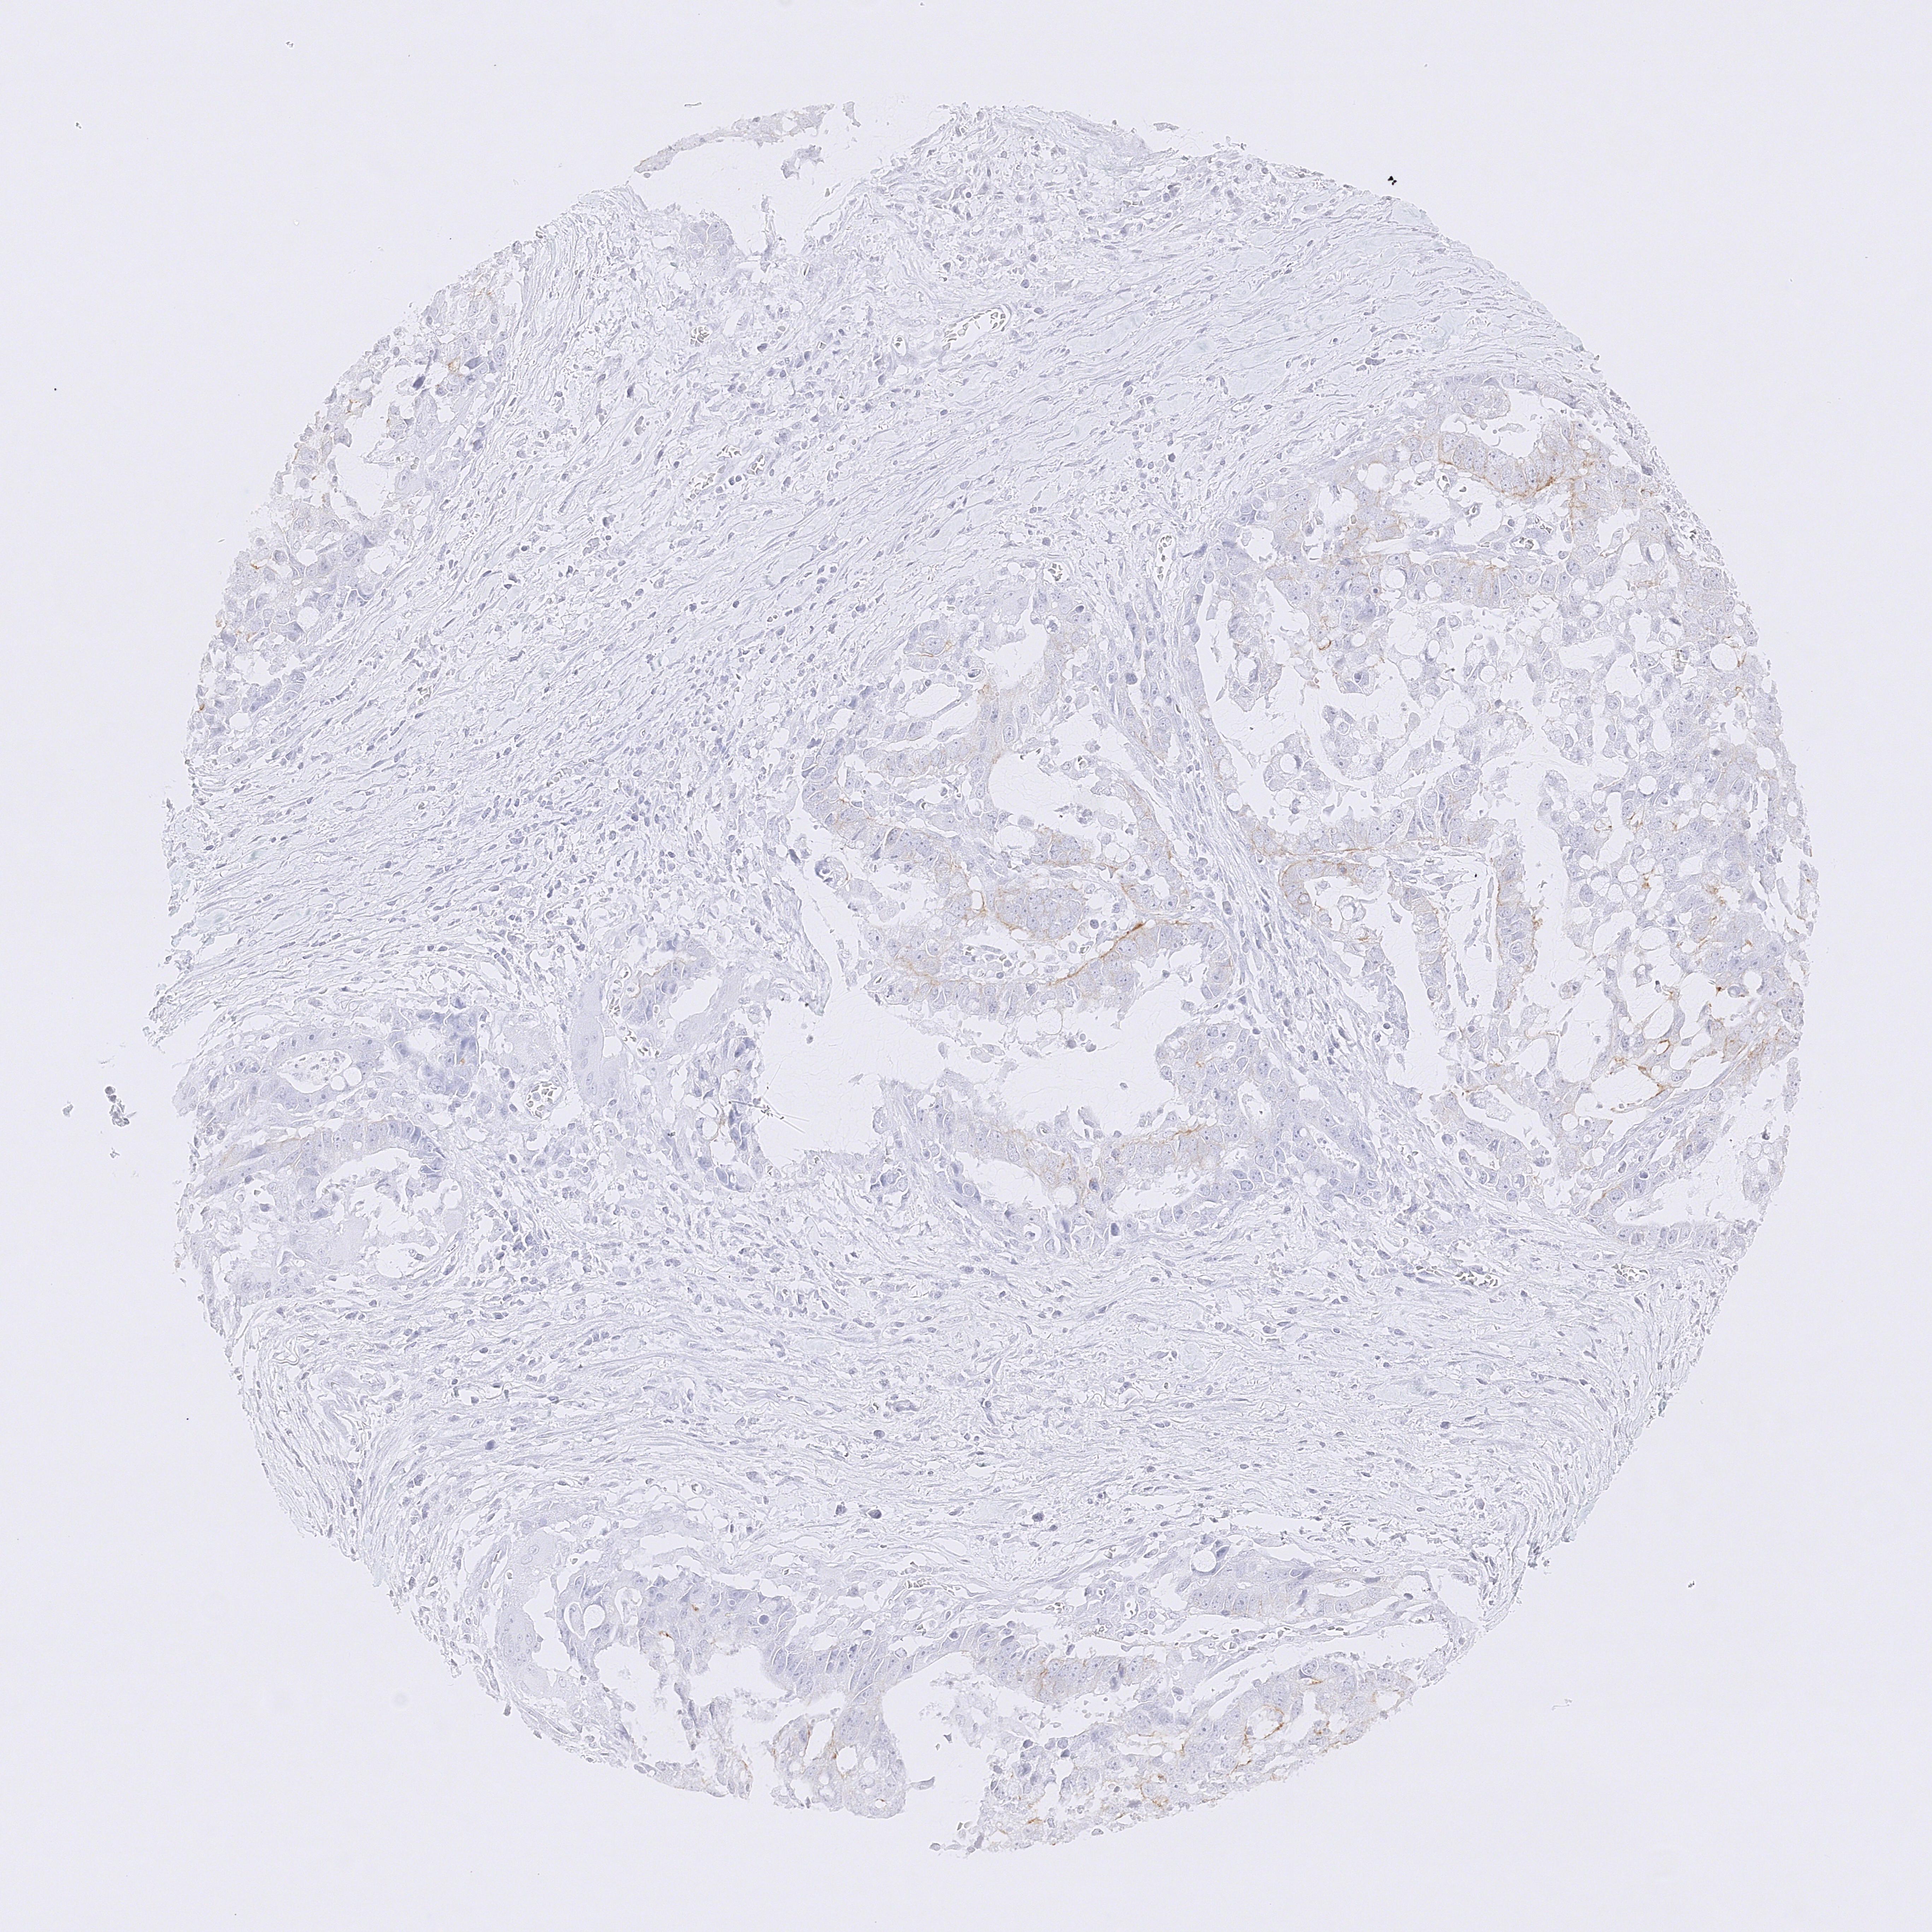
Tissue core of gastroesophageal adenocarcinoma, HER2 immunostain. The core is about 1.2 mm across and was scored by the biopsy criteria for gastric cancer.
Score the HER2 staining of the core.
Negative for HER2 by immunohistochemistry (score 0).